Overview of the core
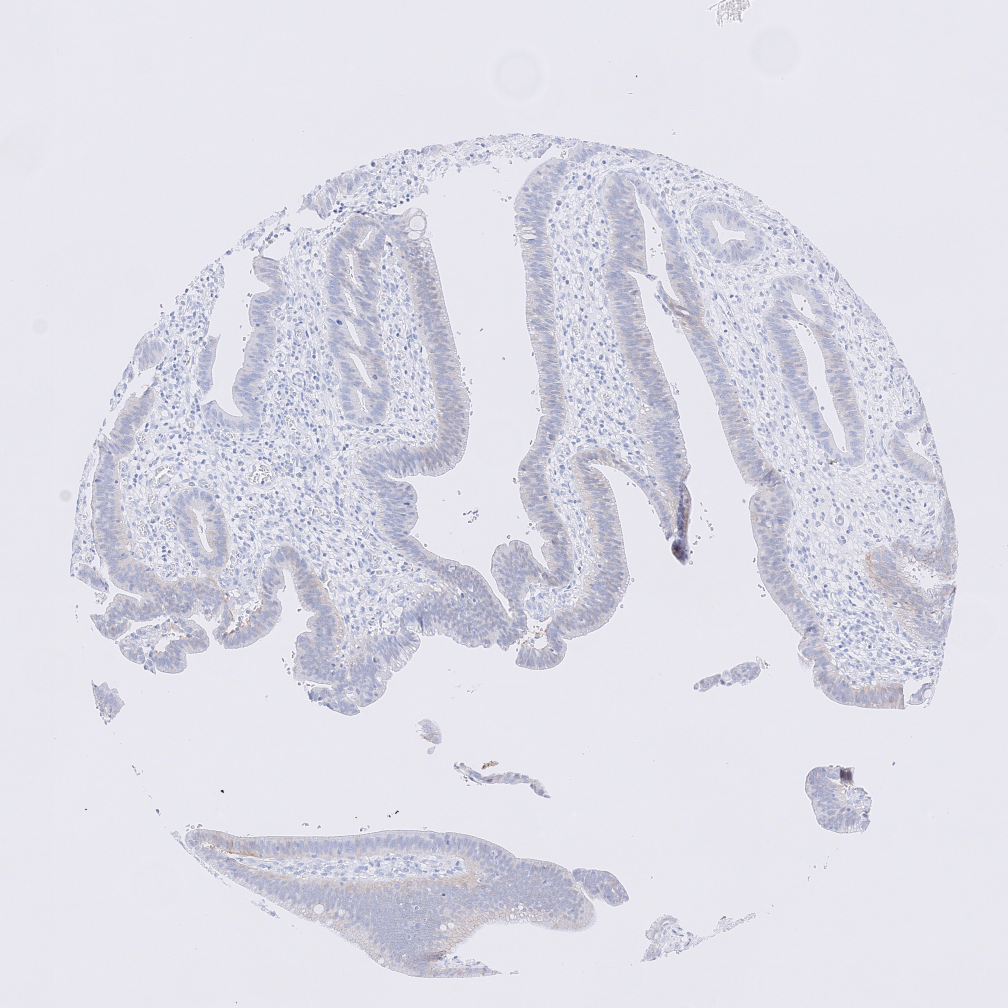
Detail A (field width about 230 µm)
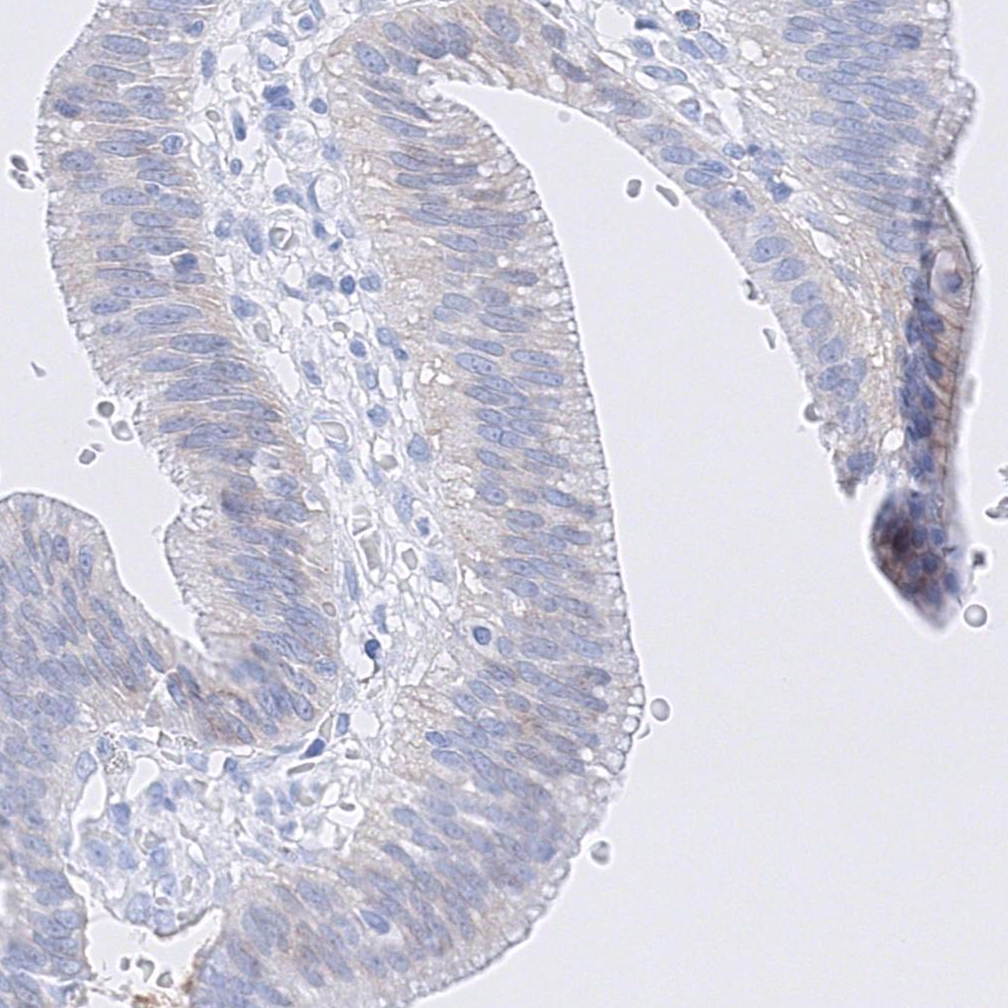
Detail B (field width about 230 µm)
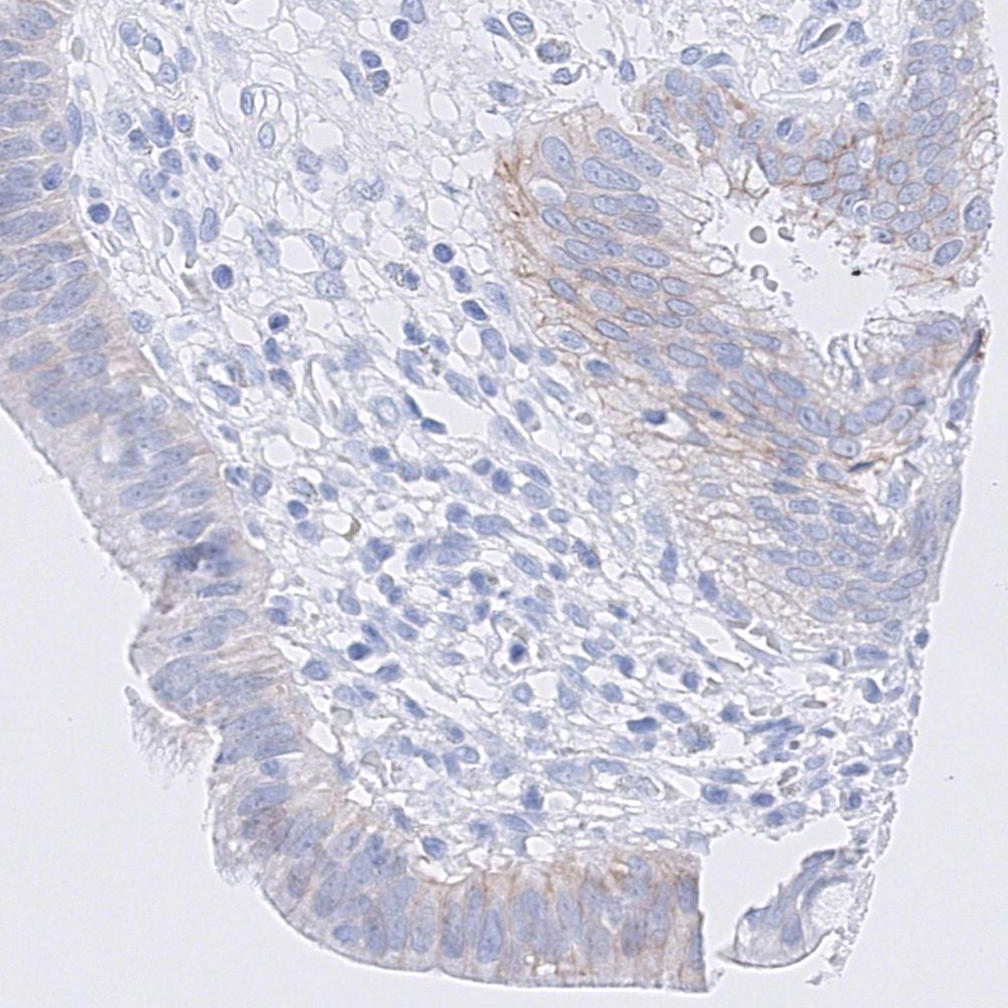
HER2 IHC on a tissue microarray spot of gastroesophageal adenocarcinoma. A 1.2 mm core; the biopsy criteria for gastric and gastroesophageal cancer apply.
HER2 IHC score: 0
Interpretation: negative